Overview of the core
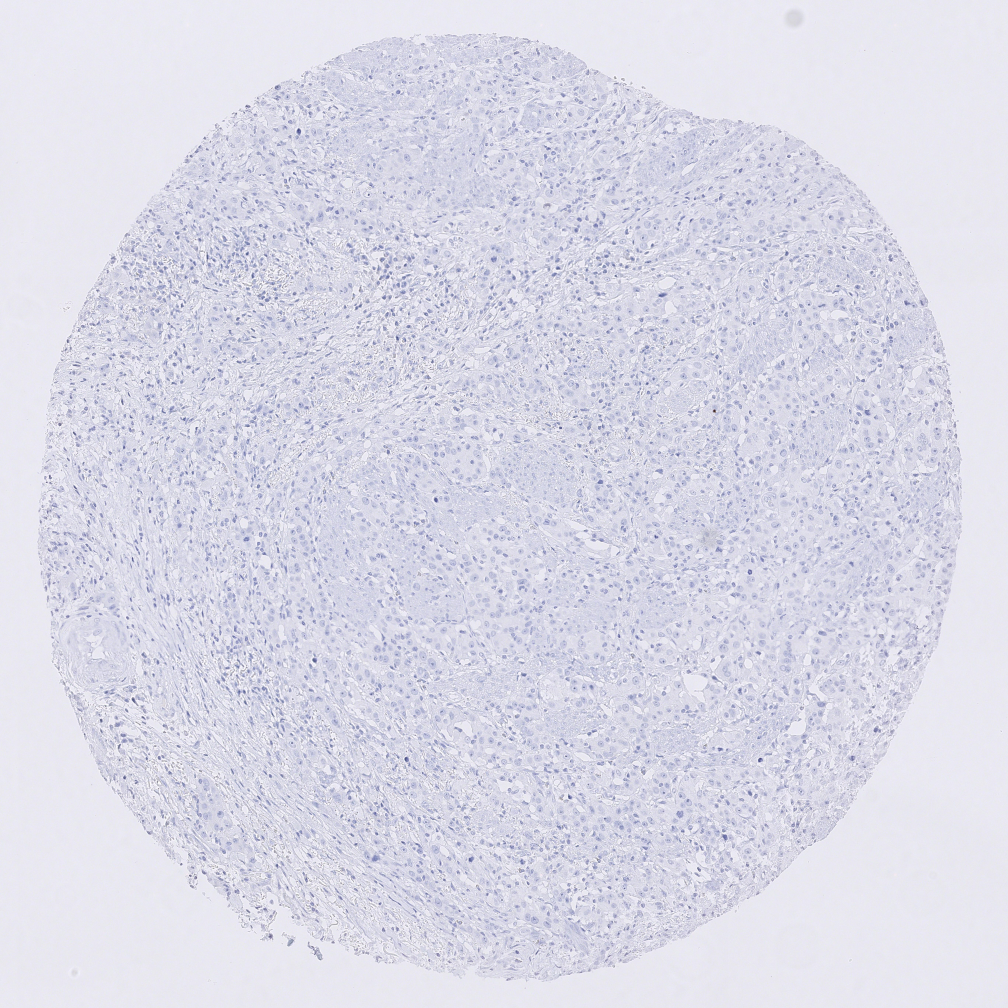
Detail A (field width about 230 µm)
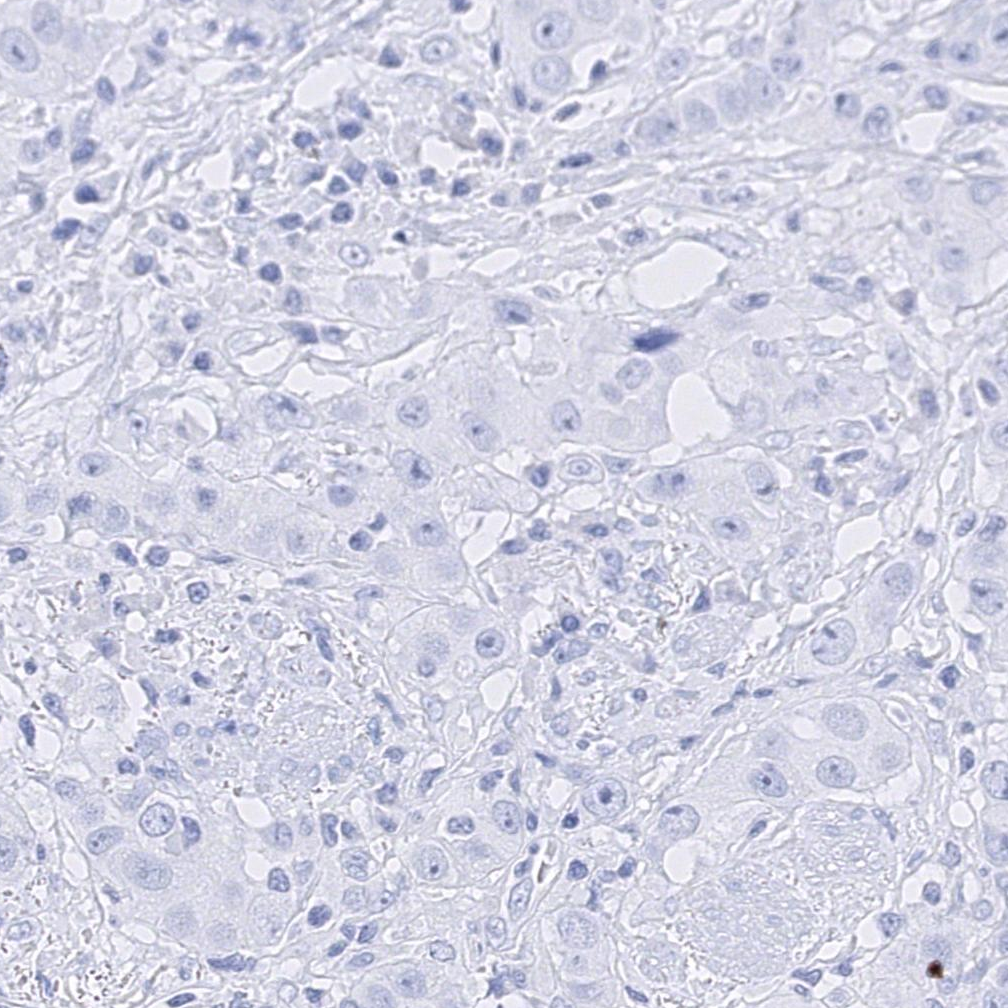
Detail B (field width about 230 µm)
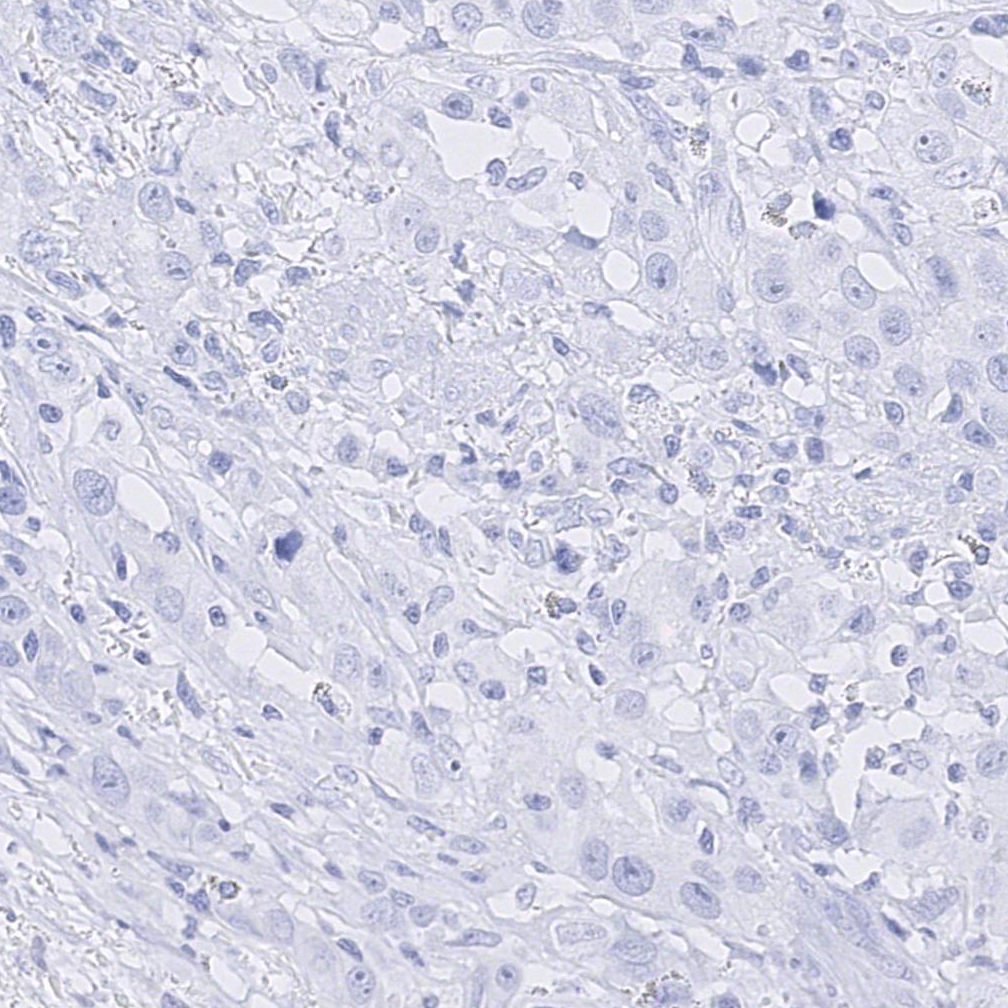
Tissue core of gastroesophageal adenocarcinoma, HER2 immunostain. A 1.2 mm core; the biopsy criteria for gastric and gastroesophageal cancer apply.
HER2 score: 0
Interpretation: negative